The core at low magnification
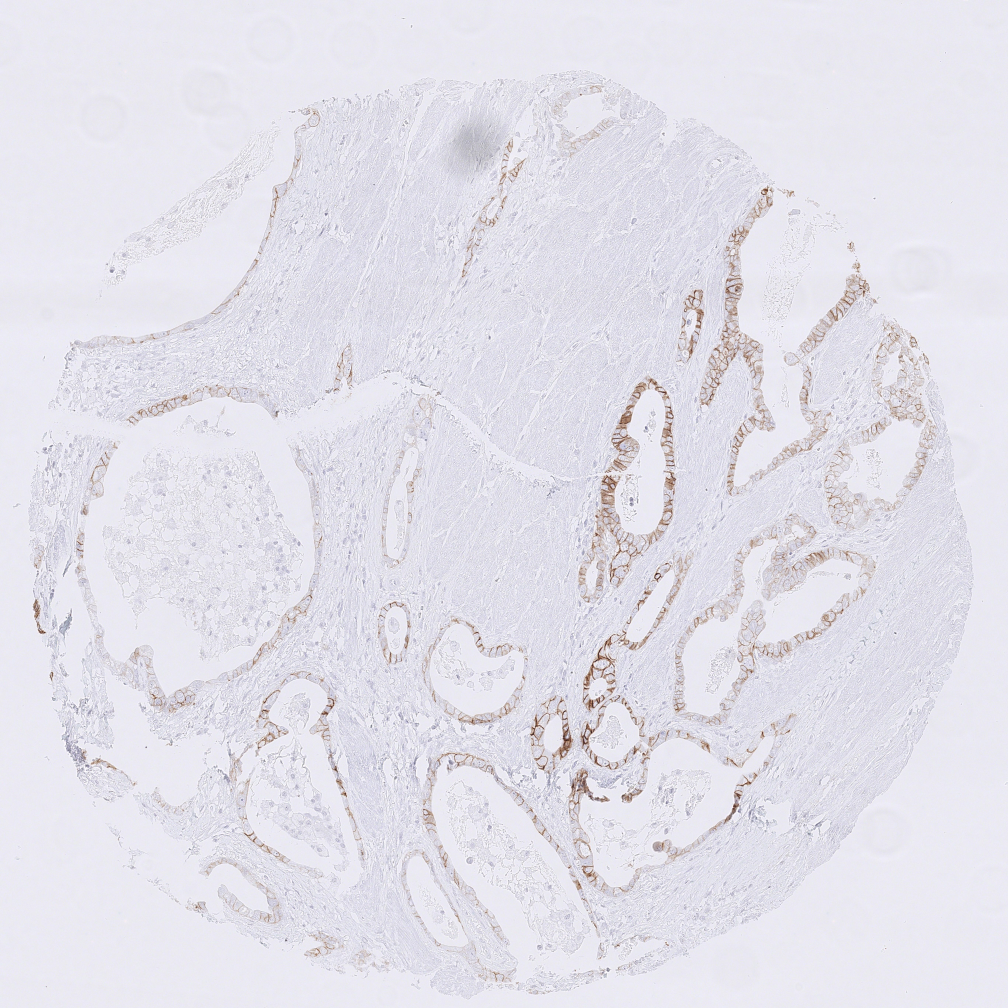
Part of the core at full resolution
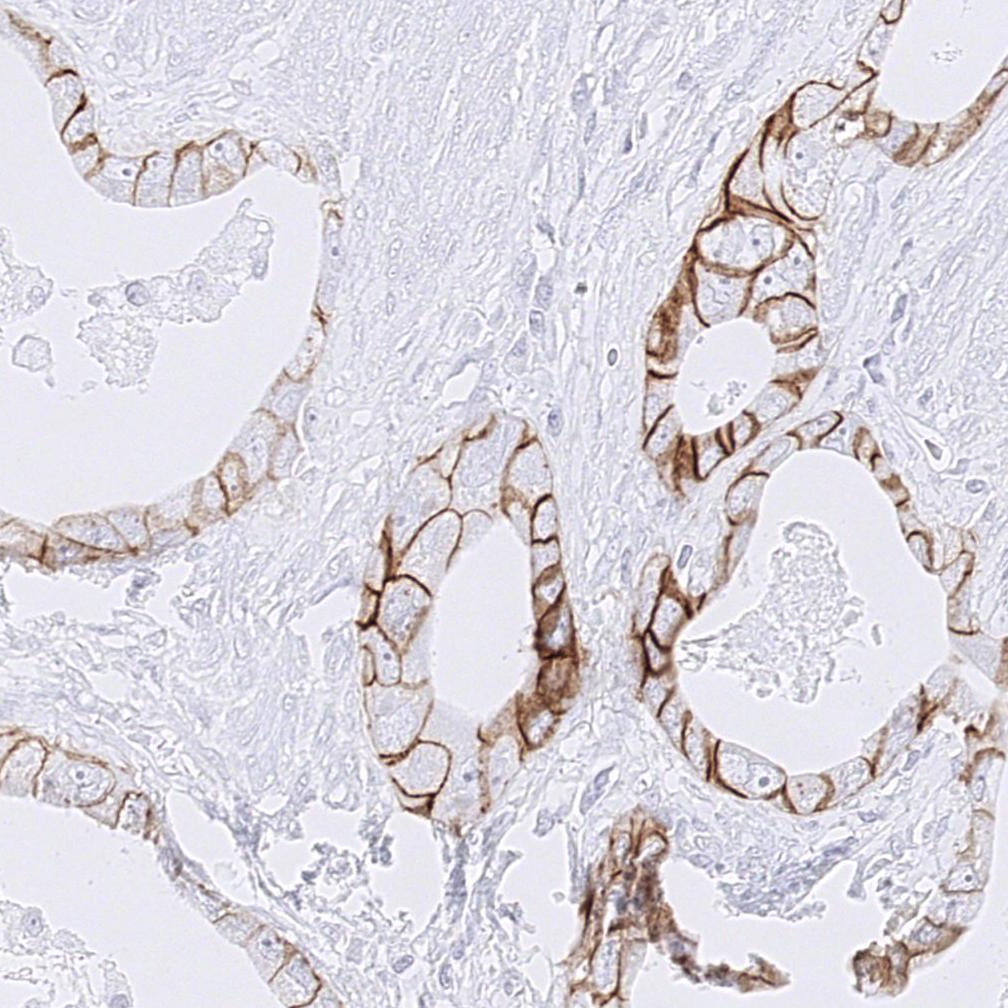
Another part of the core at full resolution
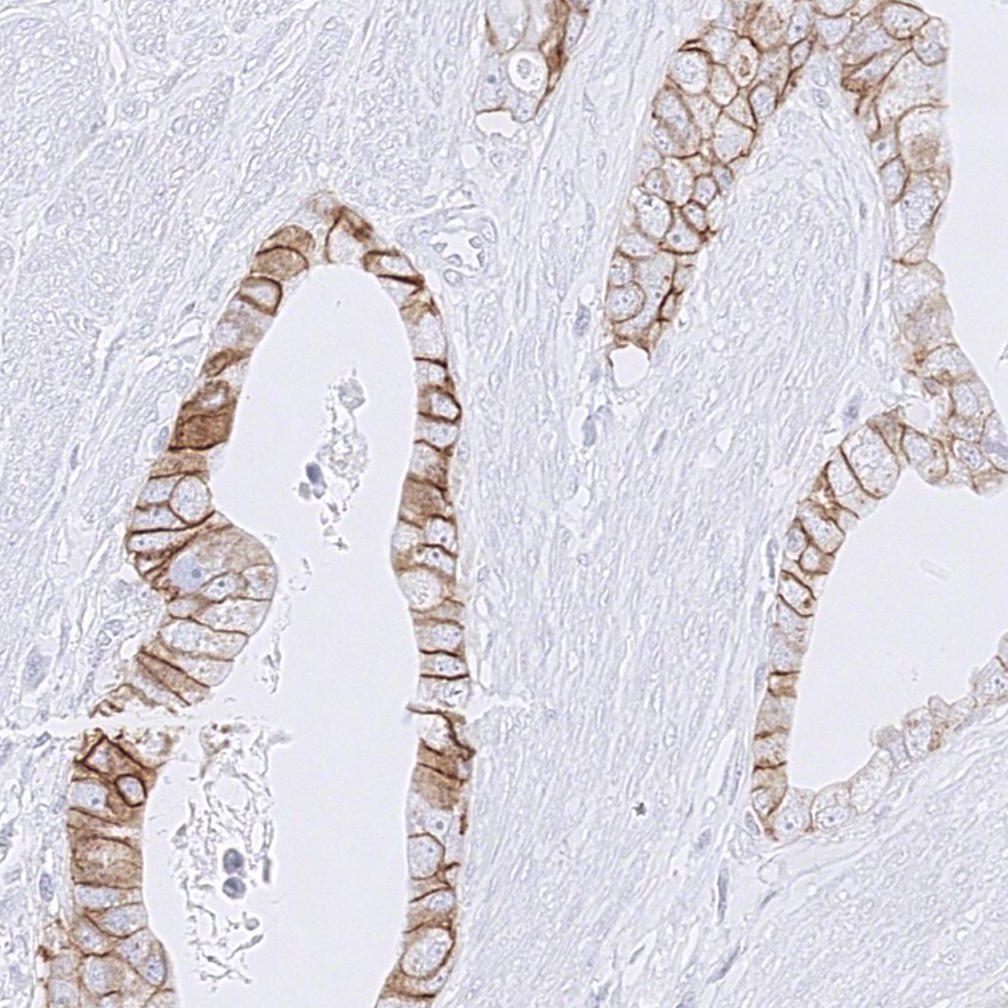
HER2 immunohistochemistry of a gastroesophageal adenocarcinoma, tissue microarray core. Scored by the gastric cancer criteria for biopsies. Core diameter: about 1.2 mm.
HER2 score: 3+
Interpretation: positive